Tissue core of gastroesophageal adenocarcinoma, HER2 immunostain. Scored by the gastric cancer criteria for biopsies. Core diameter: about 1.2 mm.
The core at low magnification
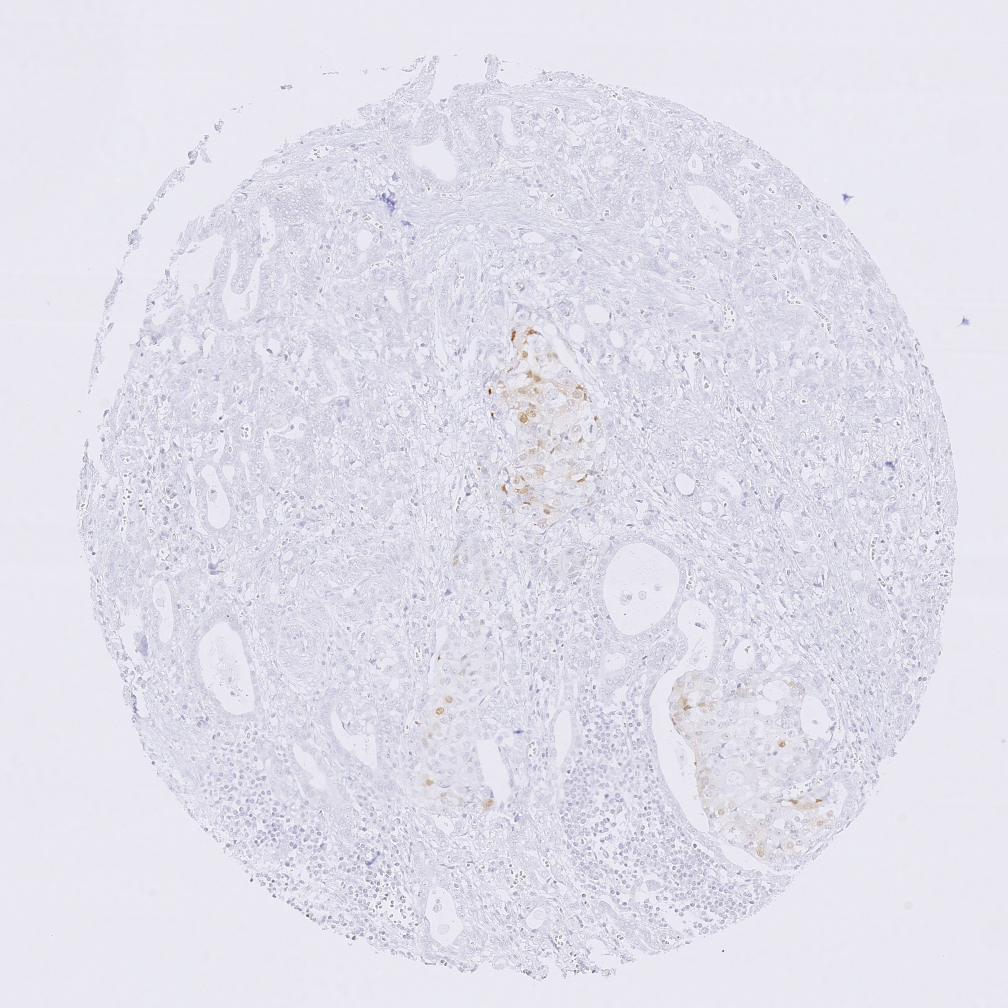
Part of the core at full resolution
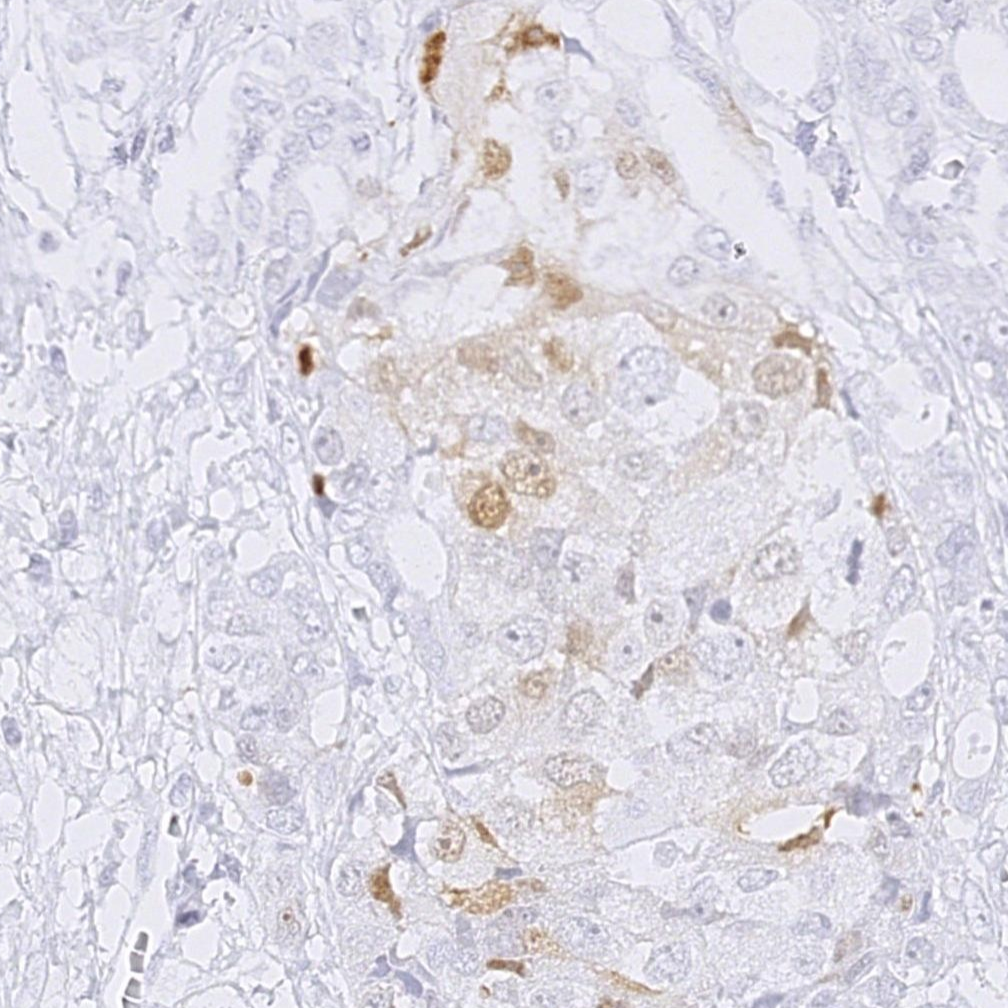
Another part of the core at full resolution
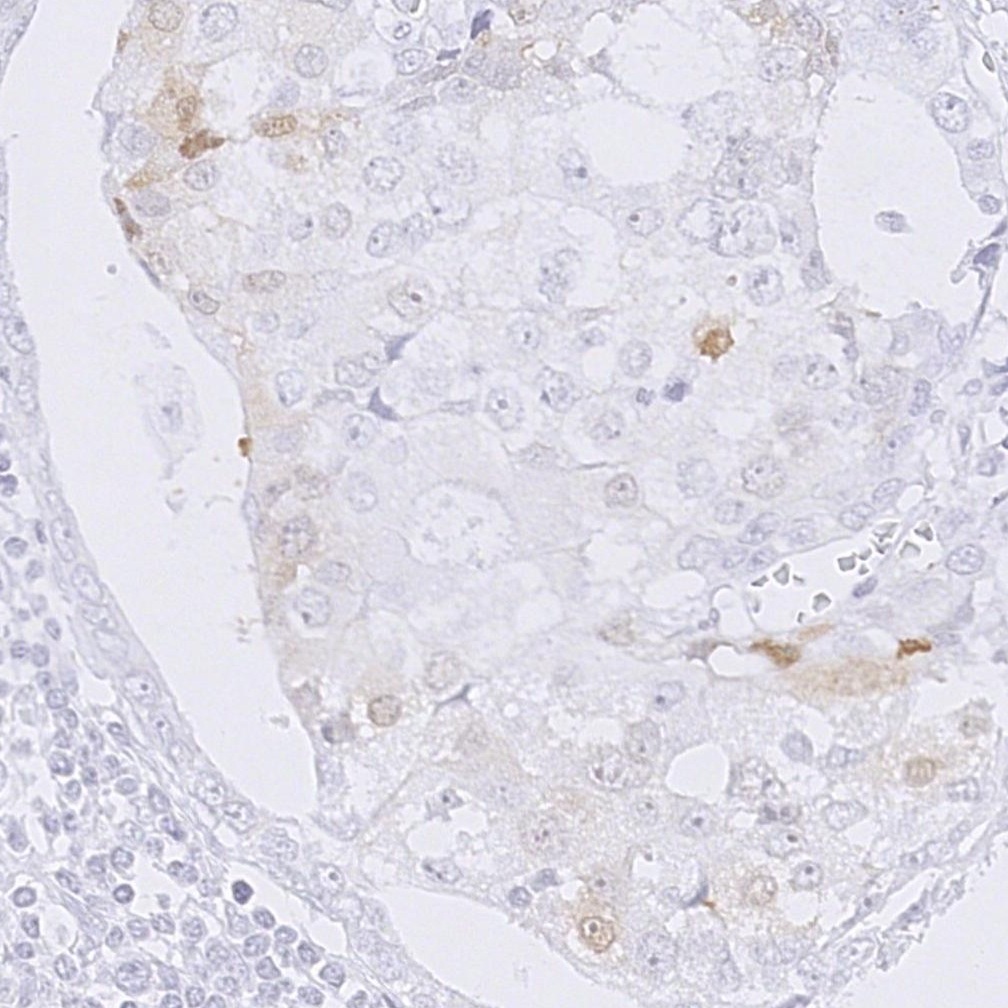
{"her2_score": "1+", "interpretation": "negative"}